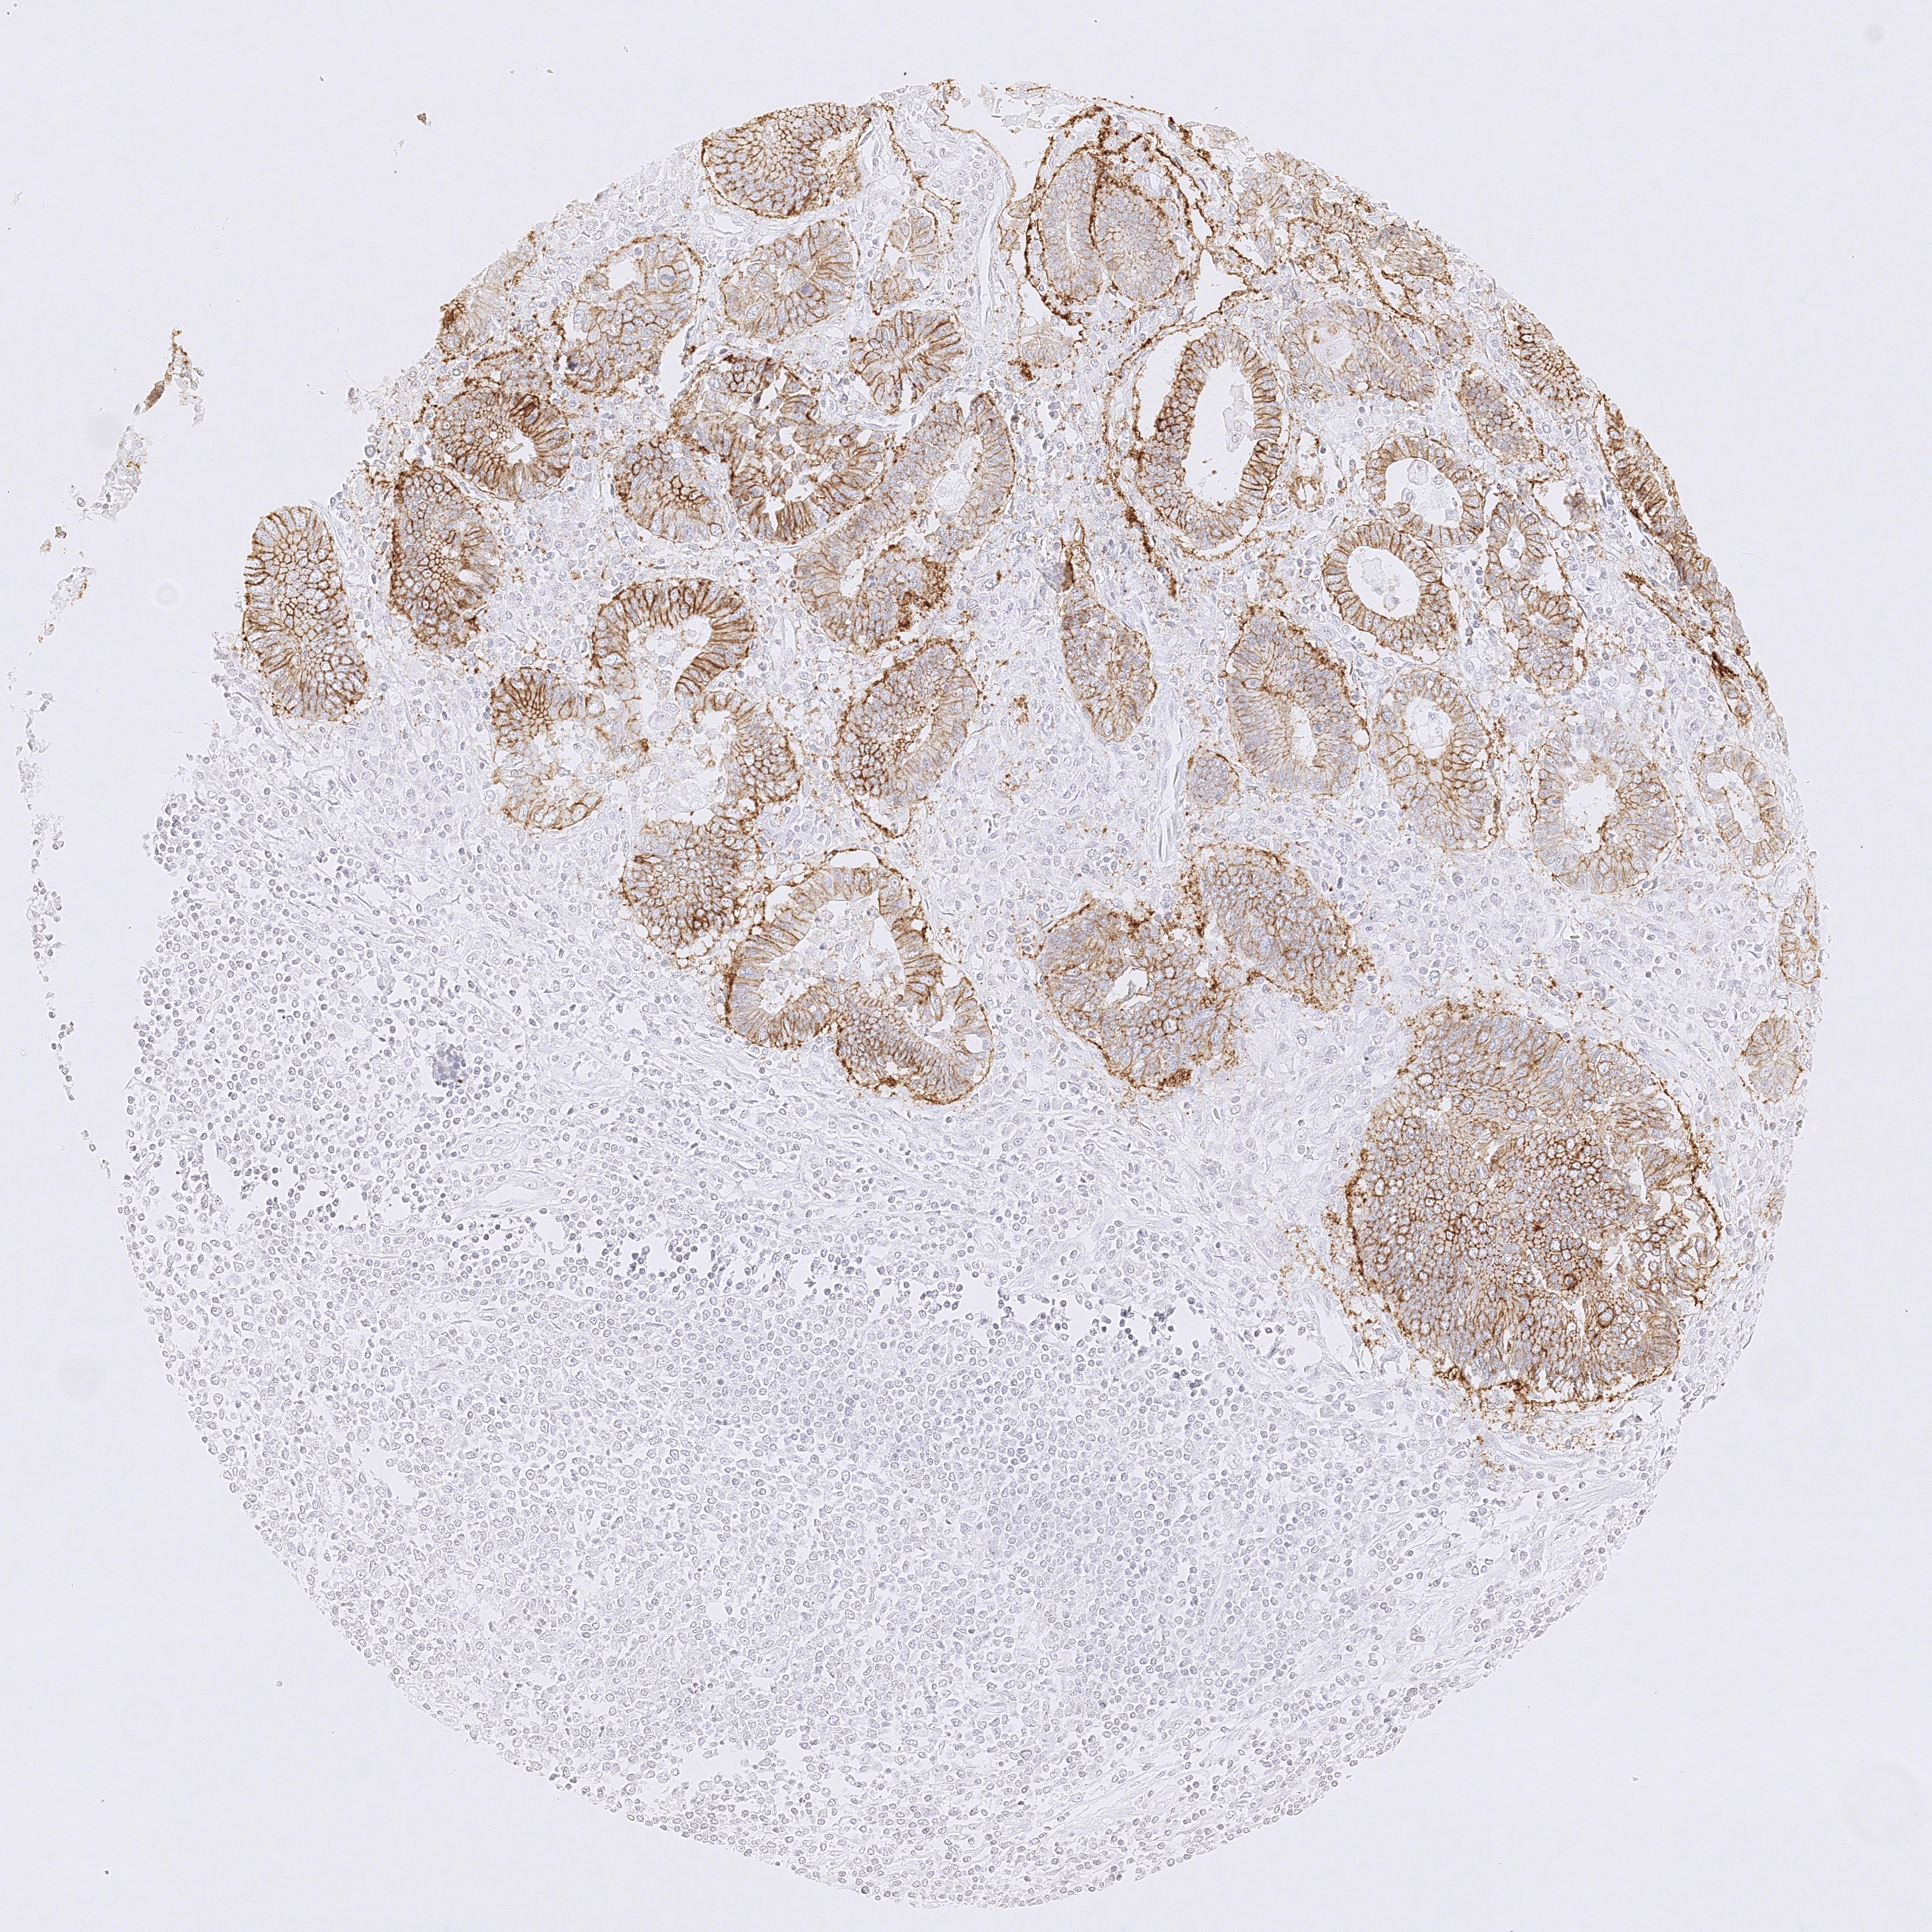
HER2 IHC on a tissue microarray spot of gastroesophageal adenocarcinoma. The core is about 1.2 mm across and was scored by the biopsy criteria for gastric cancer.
IHC score: 3+
Interpretation: positive